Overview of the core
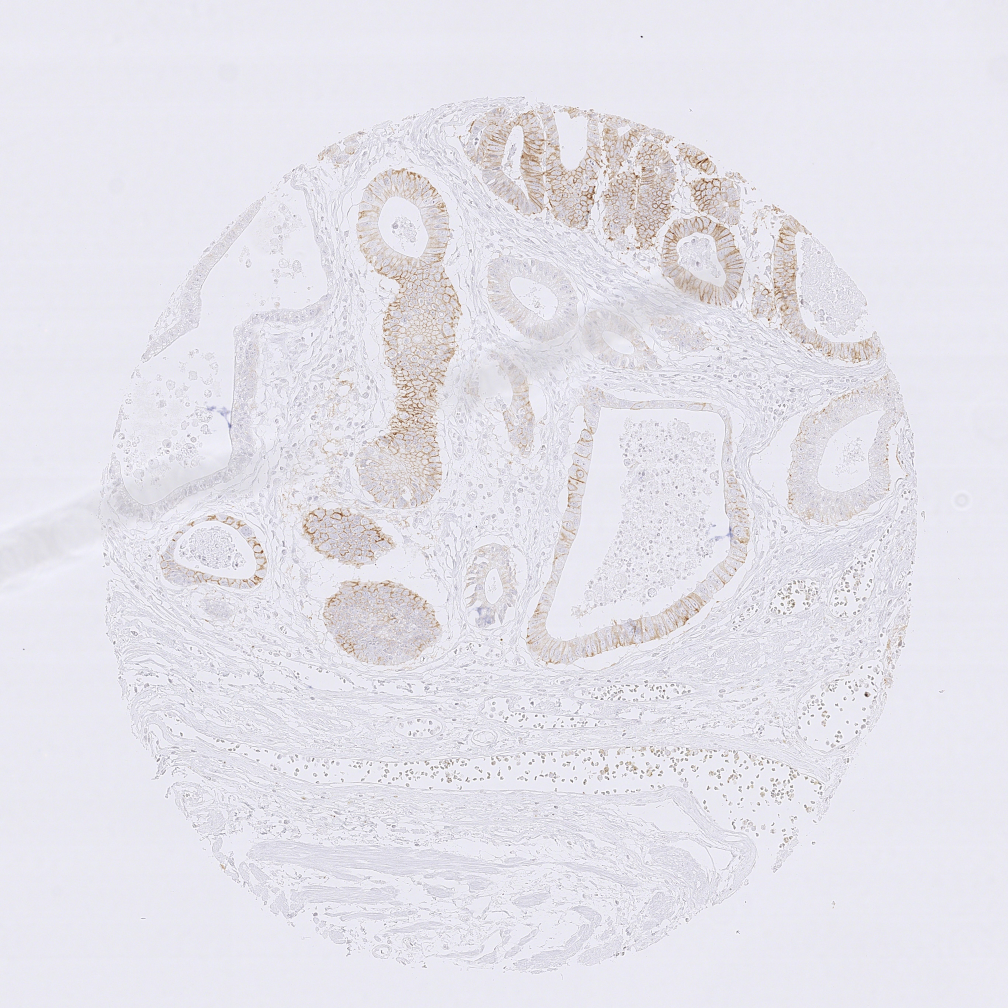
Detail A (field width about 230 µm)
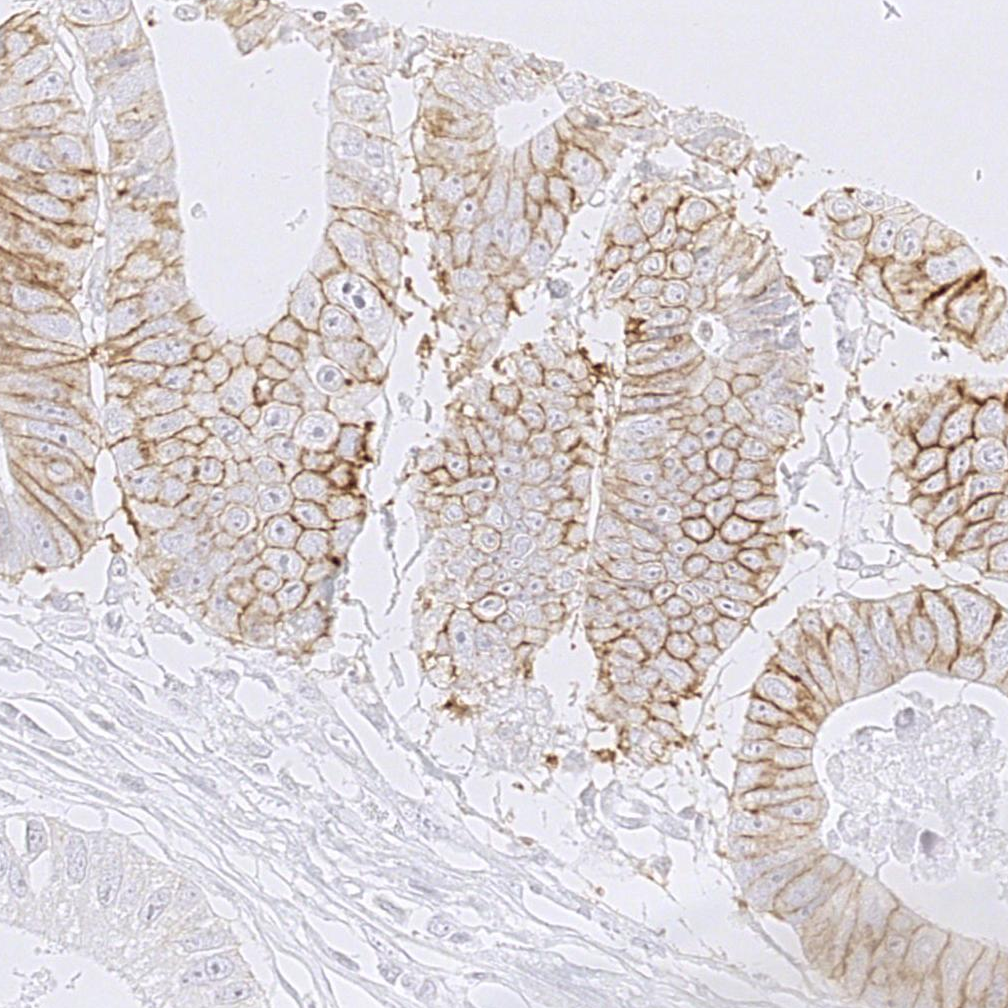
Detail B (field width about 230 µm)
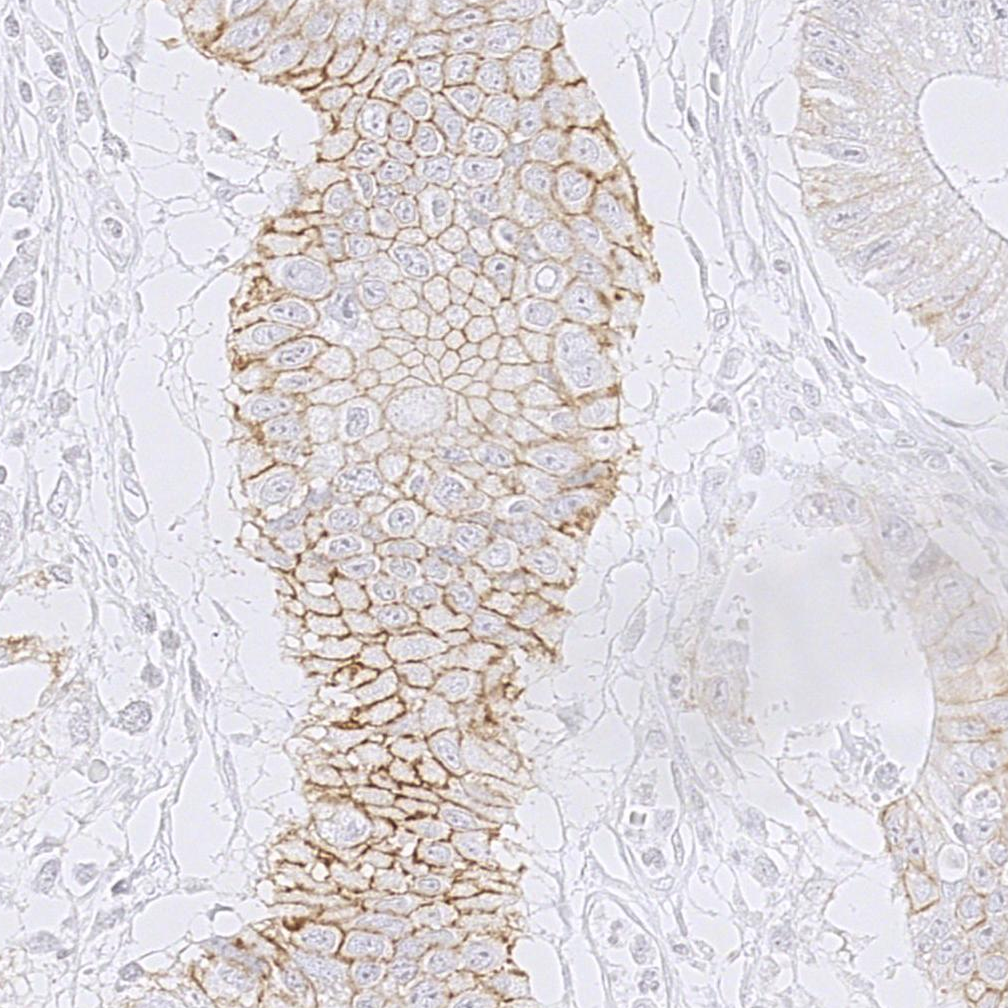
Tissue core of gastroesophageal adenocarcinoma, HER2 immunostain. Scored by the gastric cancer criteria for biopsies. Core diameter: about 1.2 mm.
HER2 IHC score: 2+, equivocal. This score means weak to moderate complete, basolateral or lateral membrane staining in a group of at least 5 tumor cells.
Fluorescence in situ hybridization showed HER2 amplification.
IHC 2+ with this result gives a final HER2 status of positive.